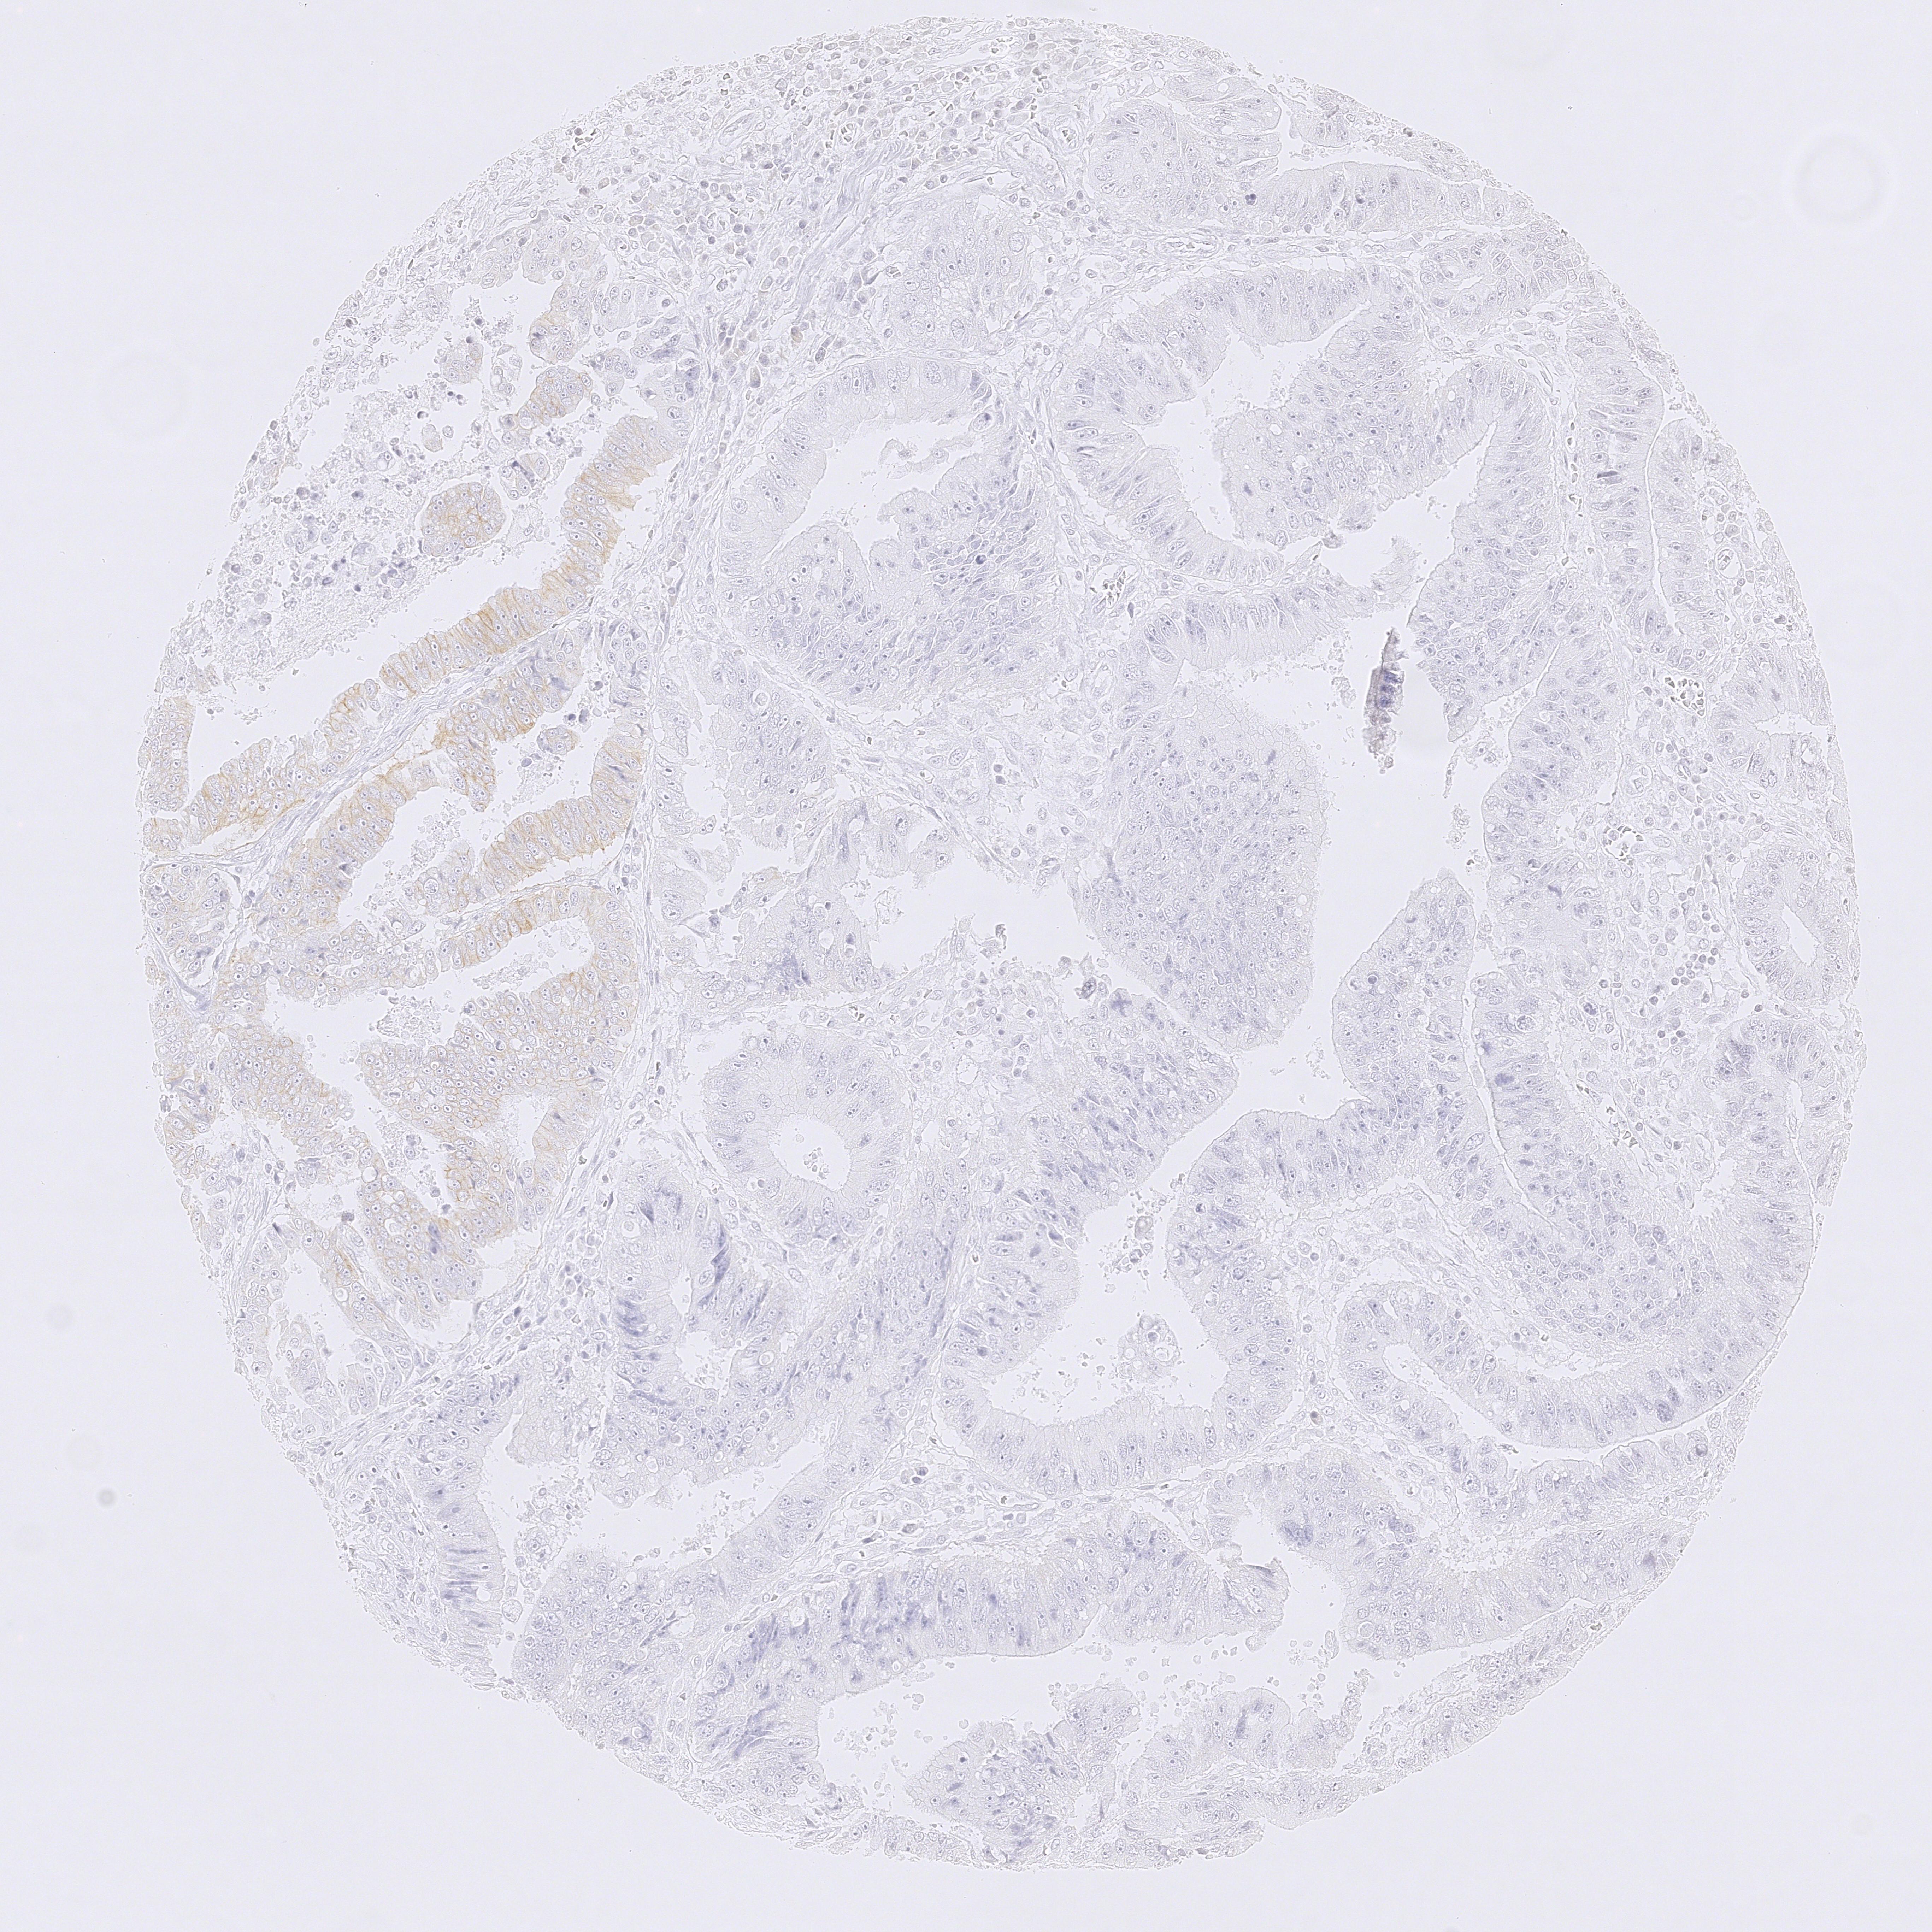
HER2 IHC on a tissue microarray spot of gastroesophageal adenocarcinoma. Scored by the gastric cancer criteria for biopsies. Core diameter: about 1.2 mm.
{"her2_score": "0", "interpretation": "negative"}